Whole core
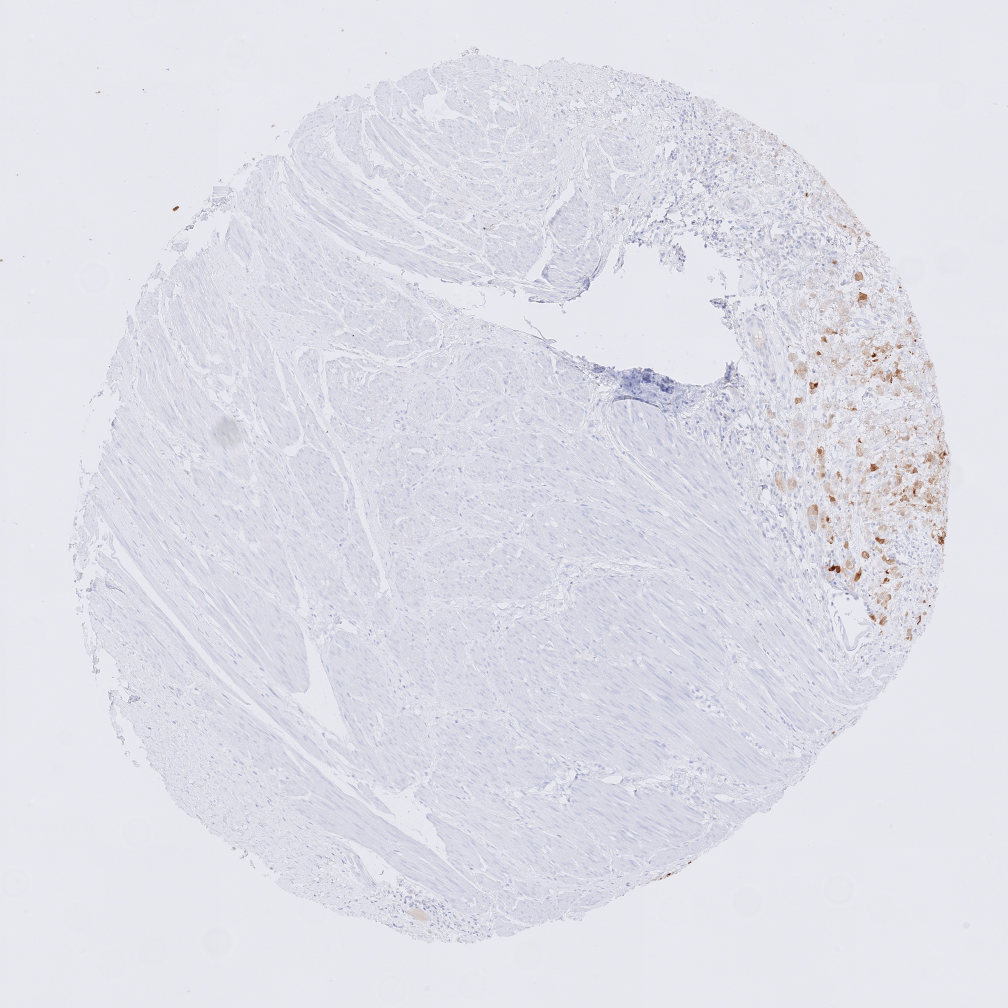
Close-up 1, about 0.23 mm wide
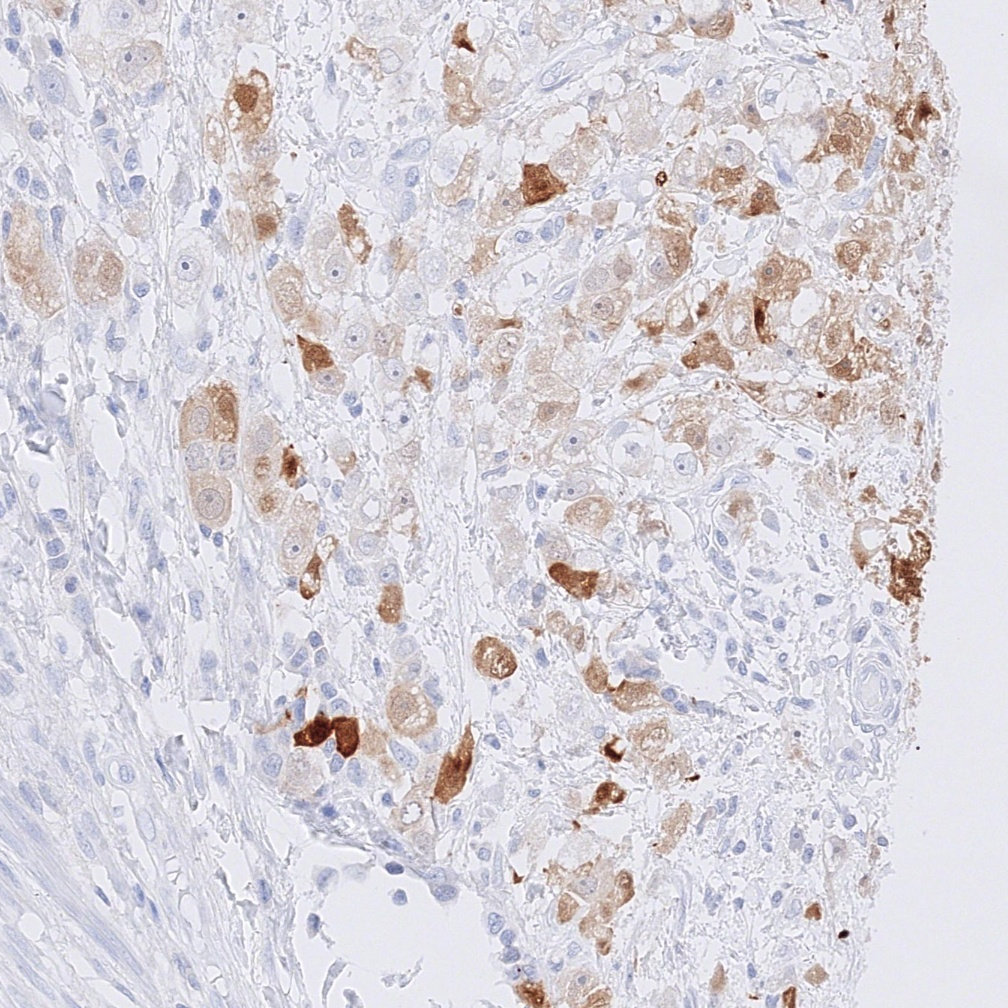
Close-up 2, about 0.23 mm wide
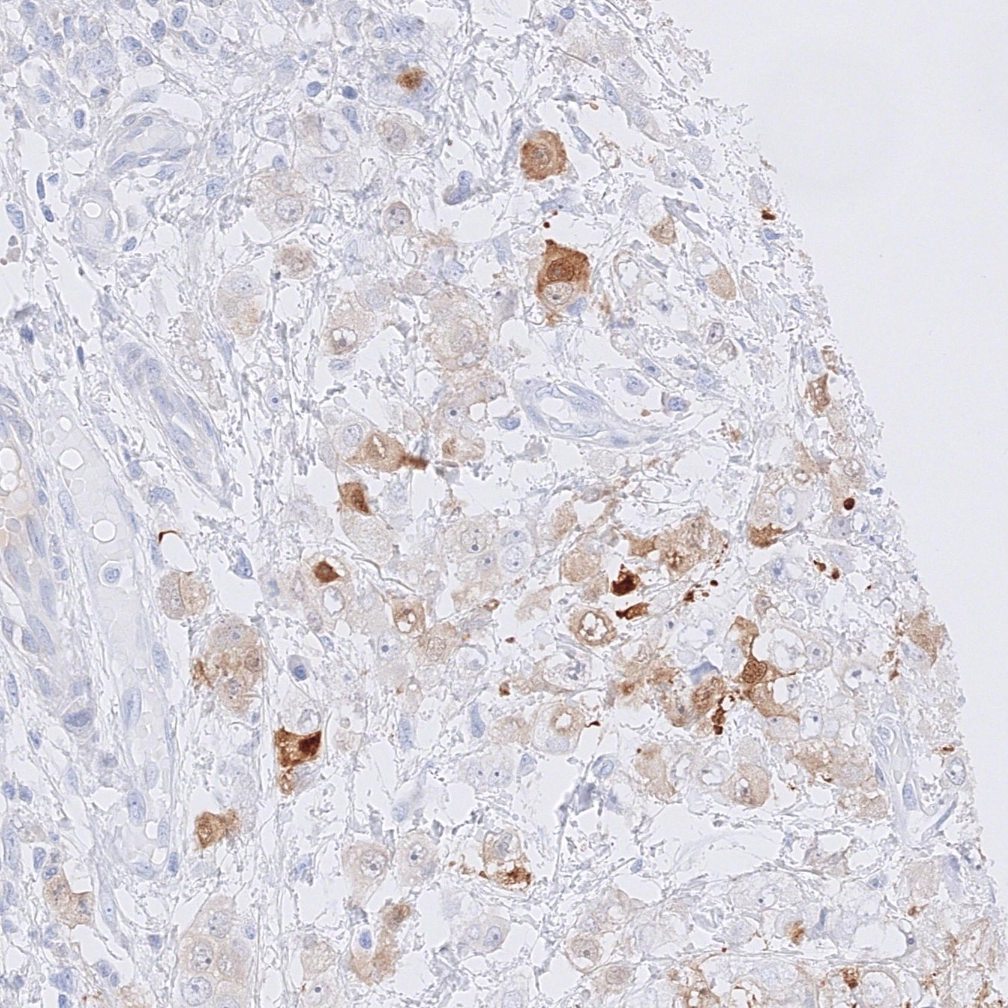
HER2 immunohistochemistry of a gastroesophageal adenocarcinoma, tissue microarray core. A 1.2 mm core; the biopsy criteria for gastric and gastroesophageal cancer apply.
{"her2_status": "negative"}